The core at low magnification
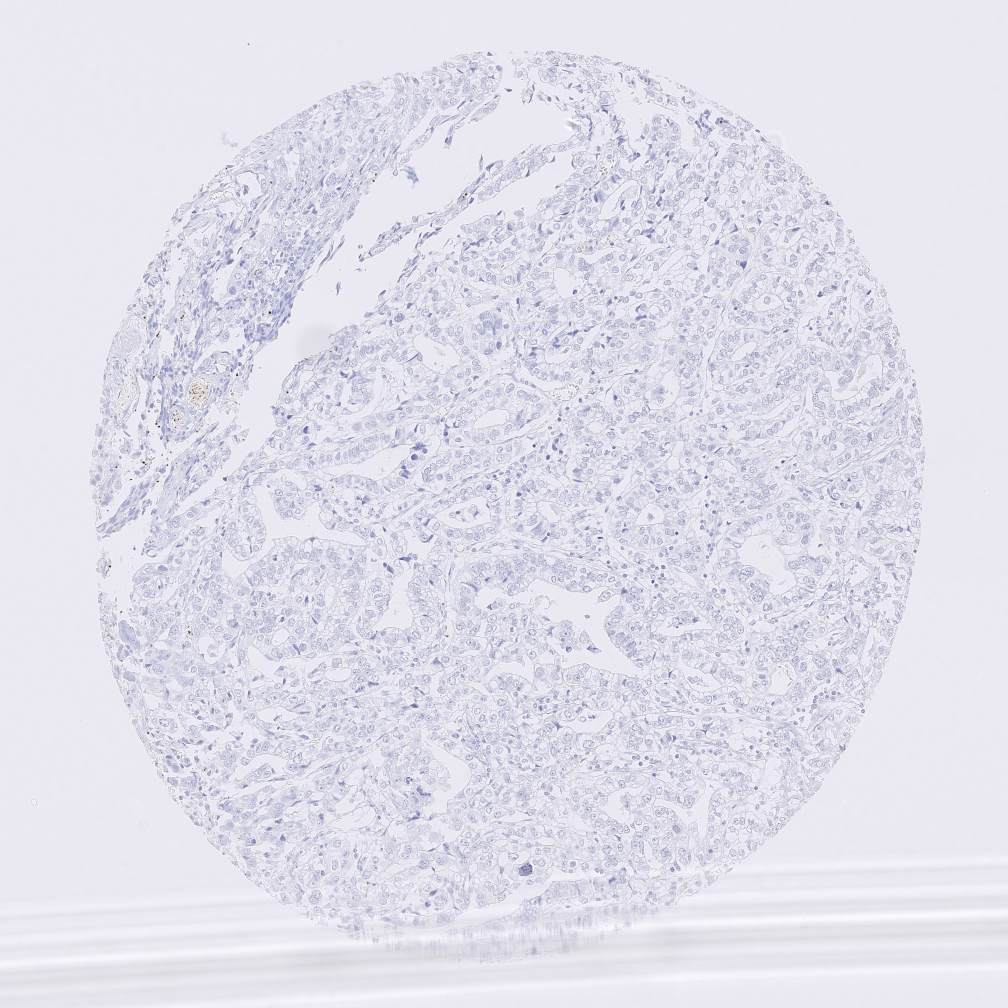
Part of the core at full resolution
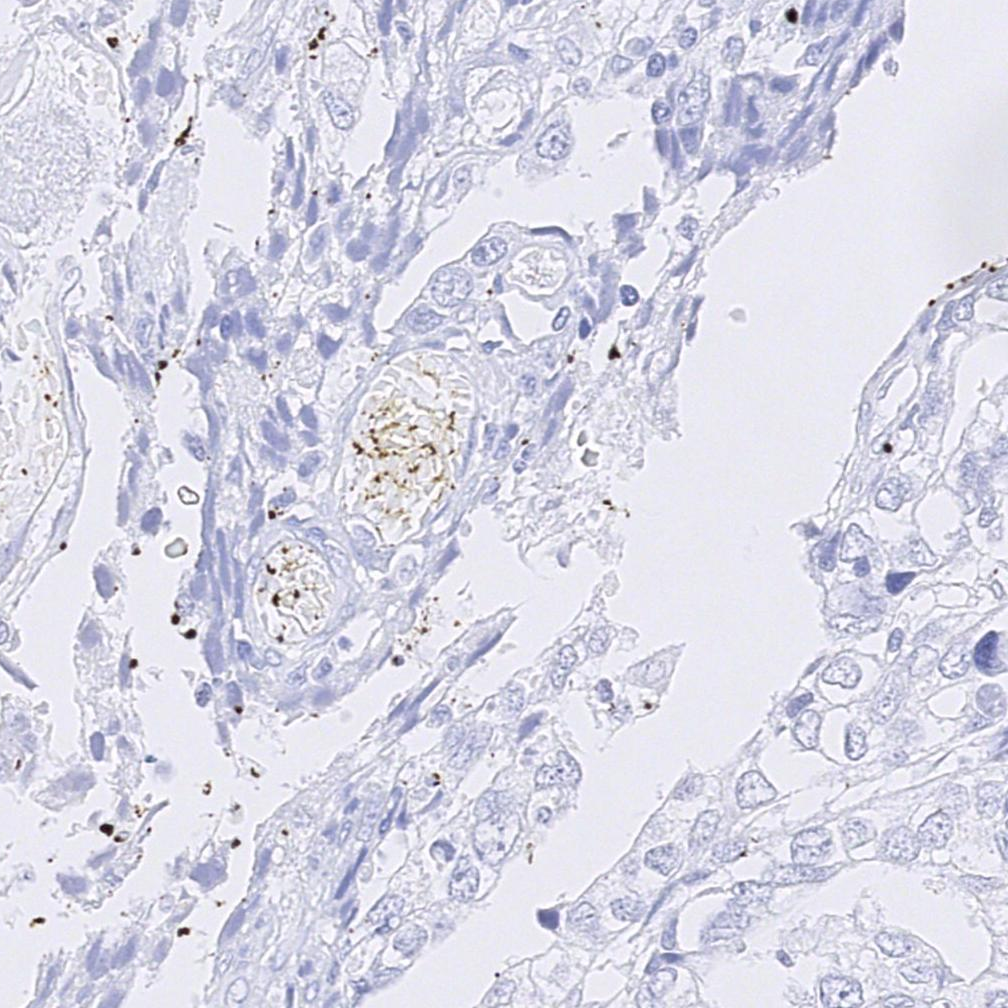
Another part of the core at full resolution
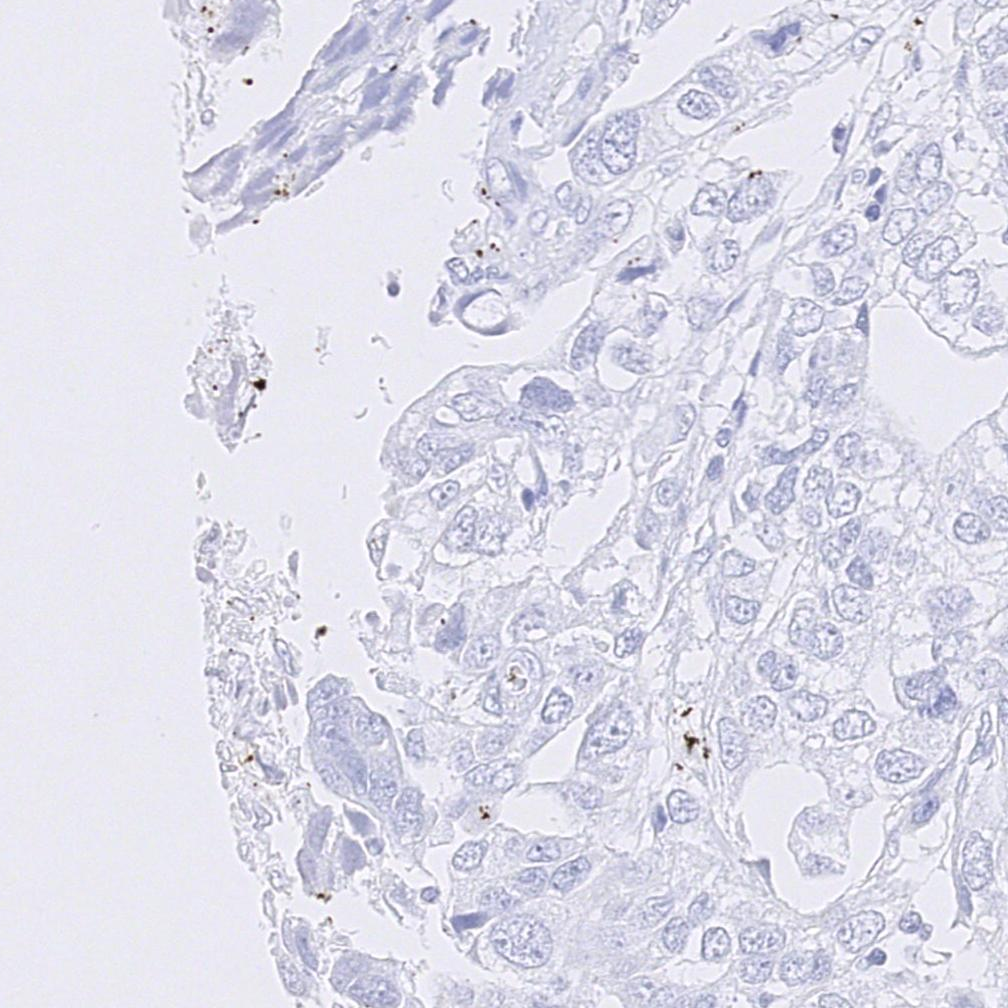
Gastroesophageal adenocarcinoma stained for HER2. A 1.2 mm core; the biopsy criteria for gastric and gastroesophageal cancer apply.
HER2 score: 0
Interpretation: negative